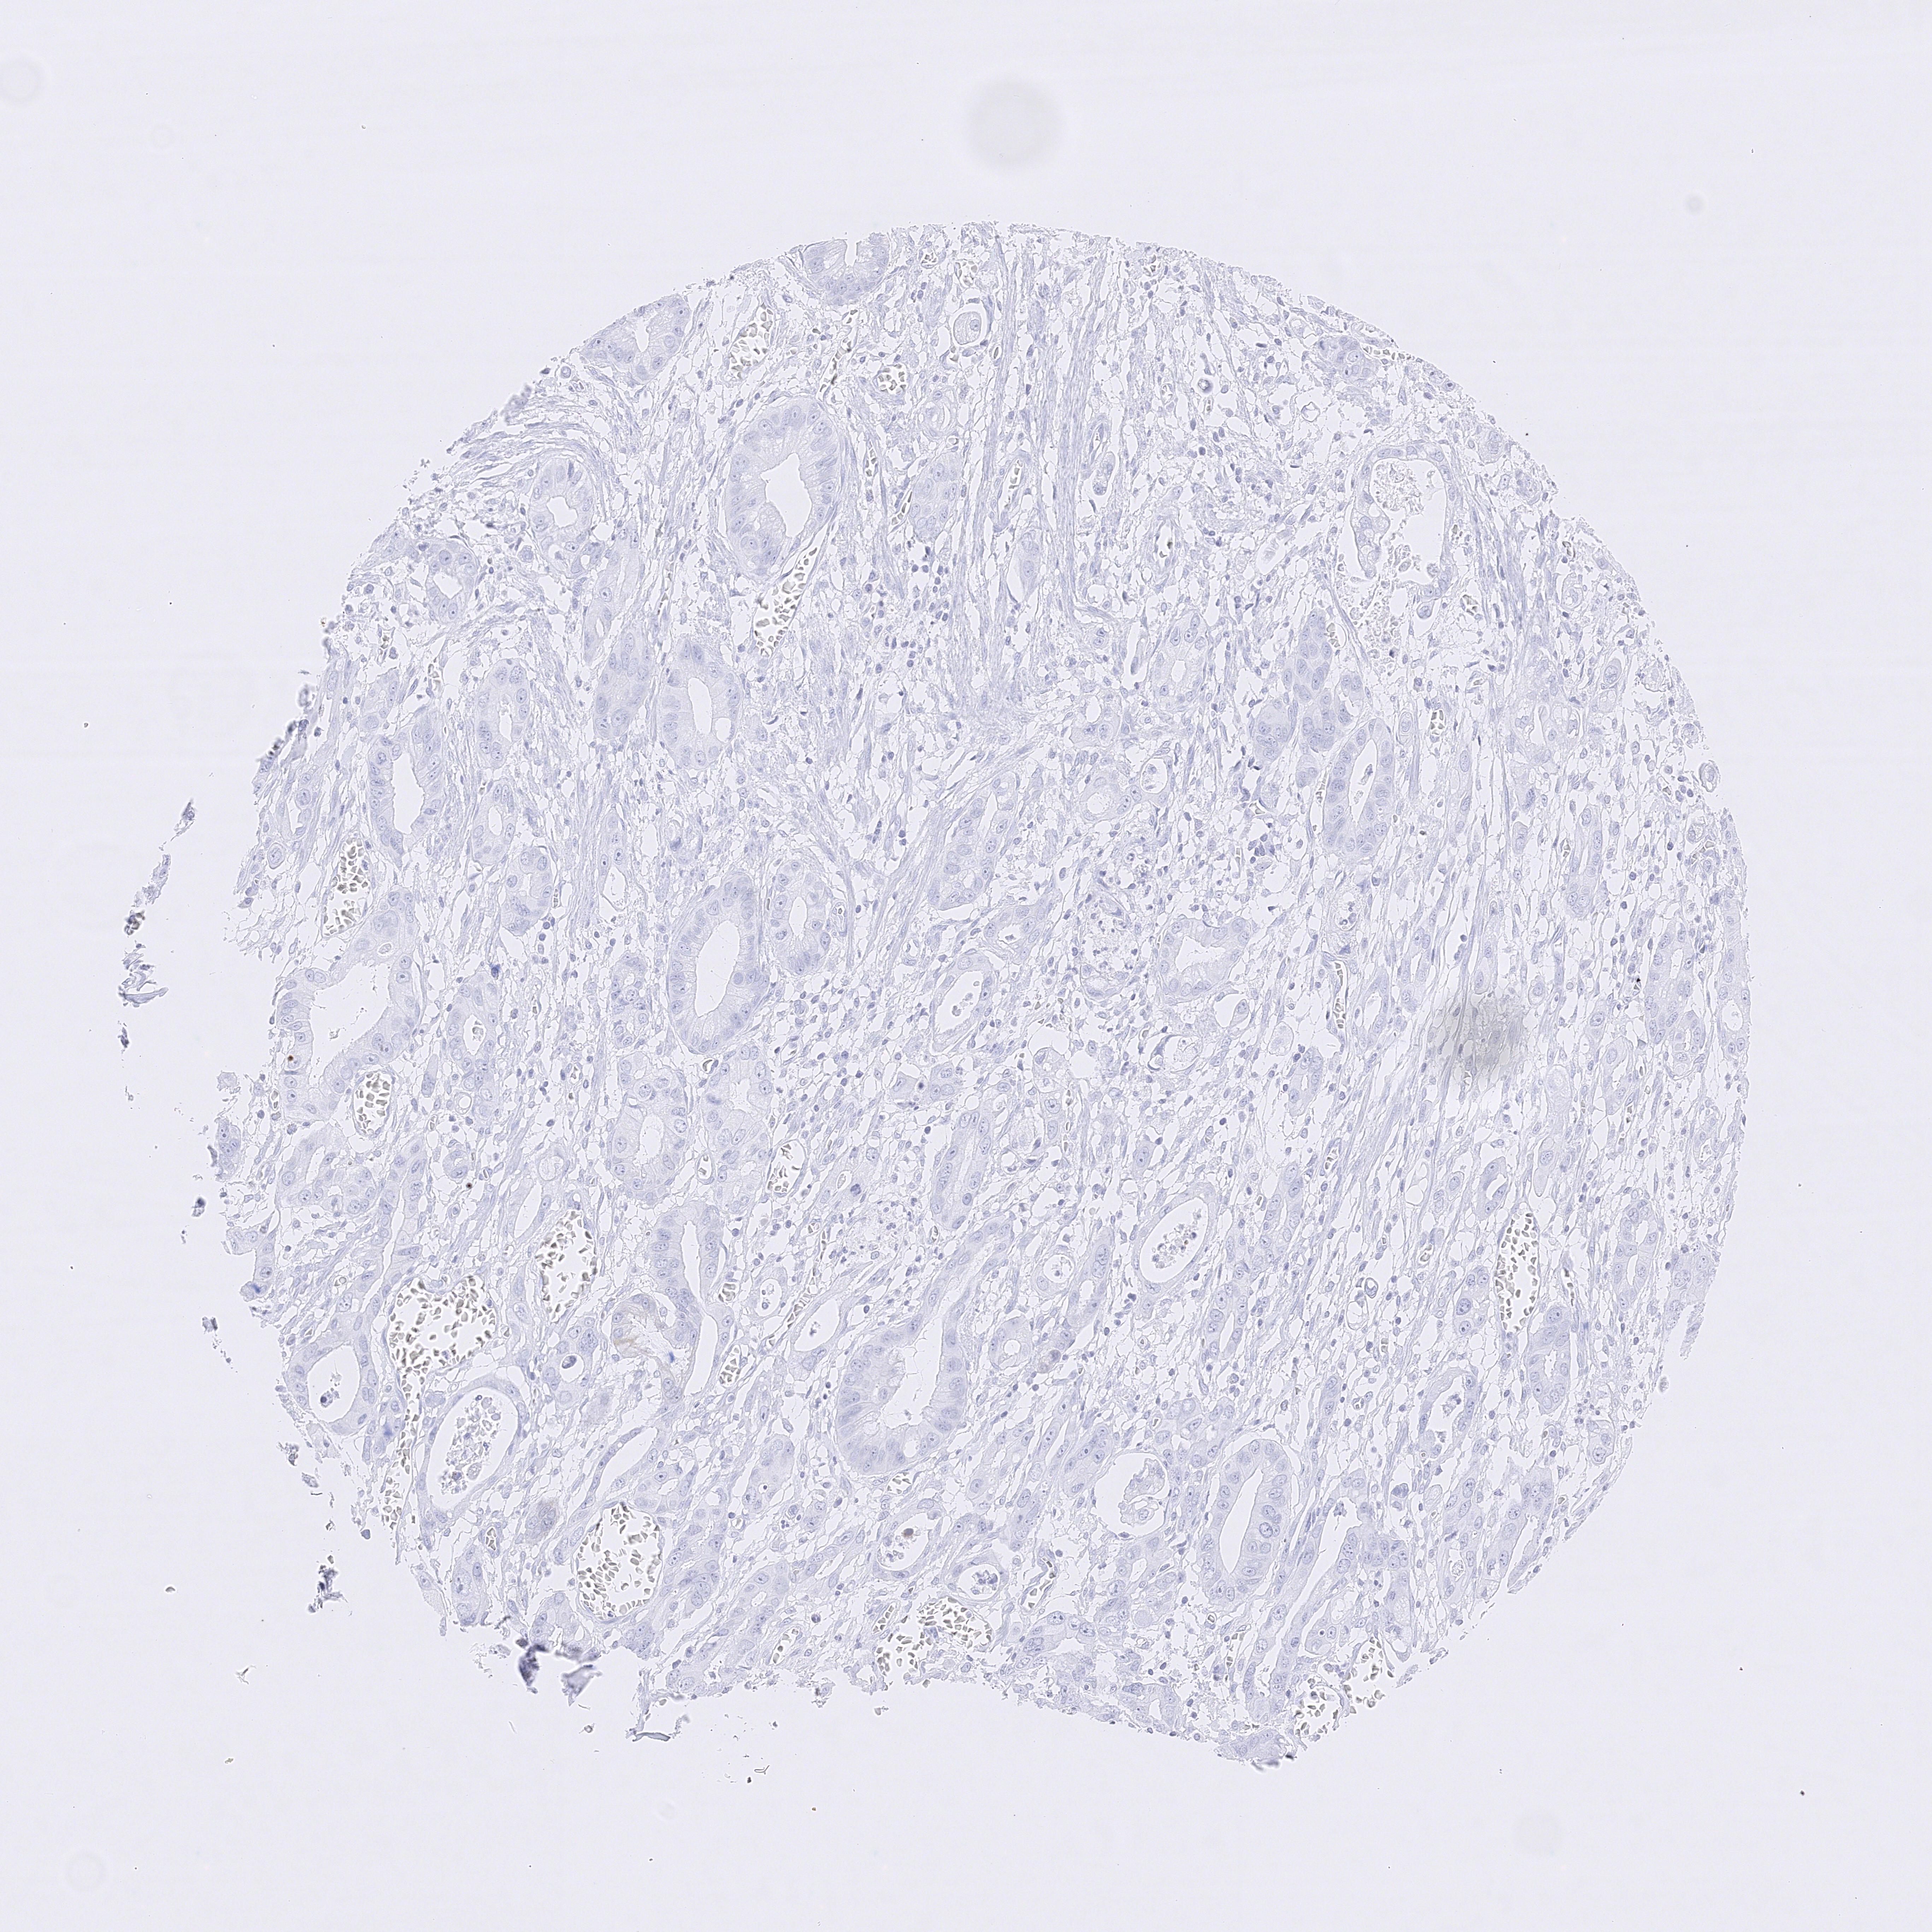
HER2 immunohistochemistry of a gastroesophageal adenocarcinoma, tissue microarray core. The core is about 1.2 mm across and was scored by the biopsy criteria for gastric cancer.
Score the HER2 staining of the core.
IHC score 0, defined as no membrane staining, or staining in fewer than 5 tumor cells. The result is negative.